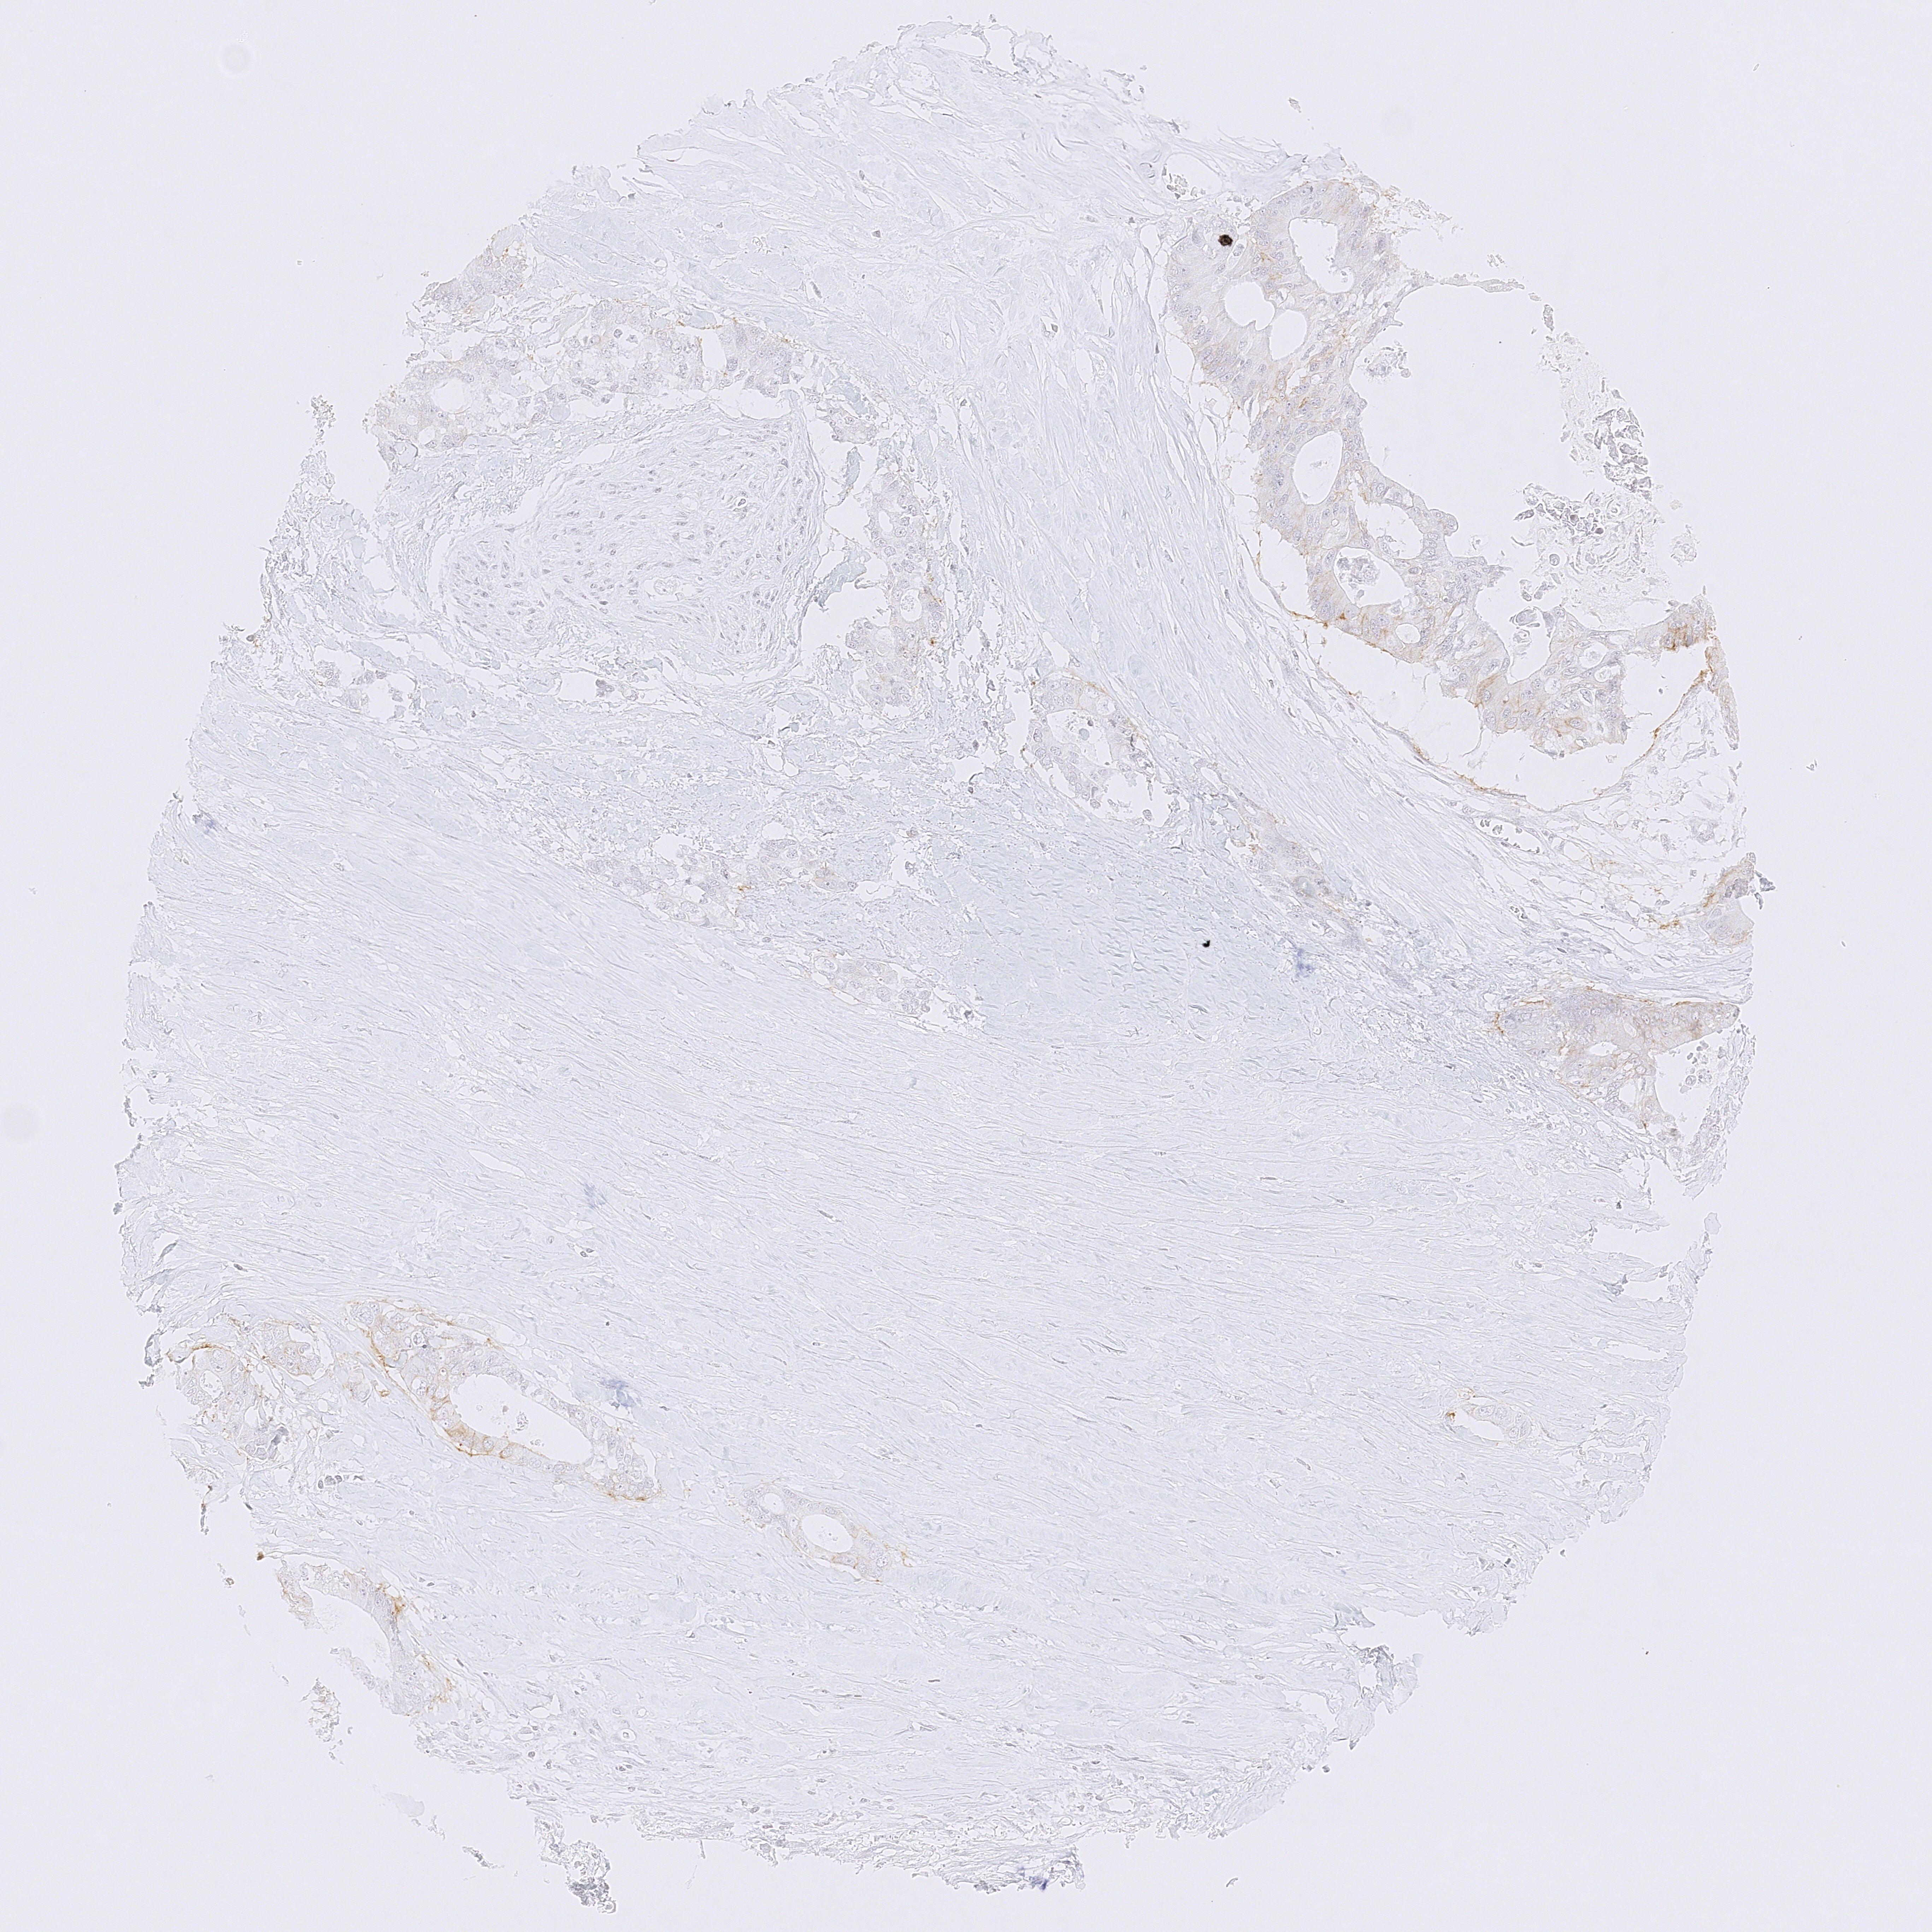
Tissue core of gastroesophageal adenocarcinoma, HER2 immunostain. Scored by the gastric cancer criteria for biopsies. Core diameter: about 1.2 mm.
Score 1+, which is negative.